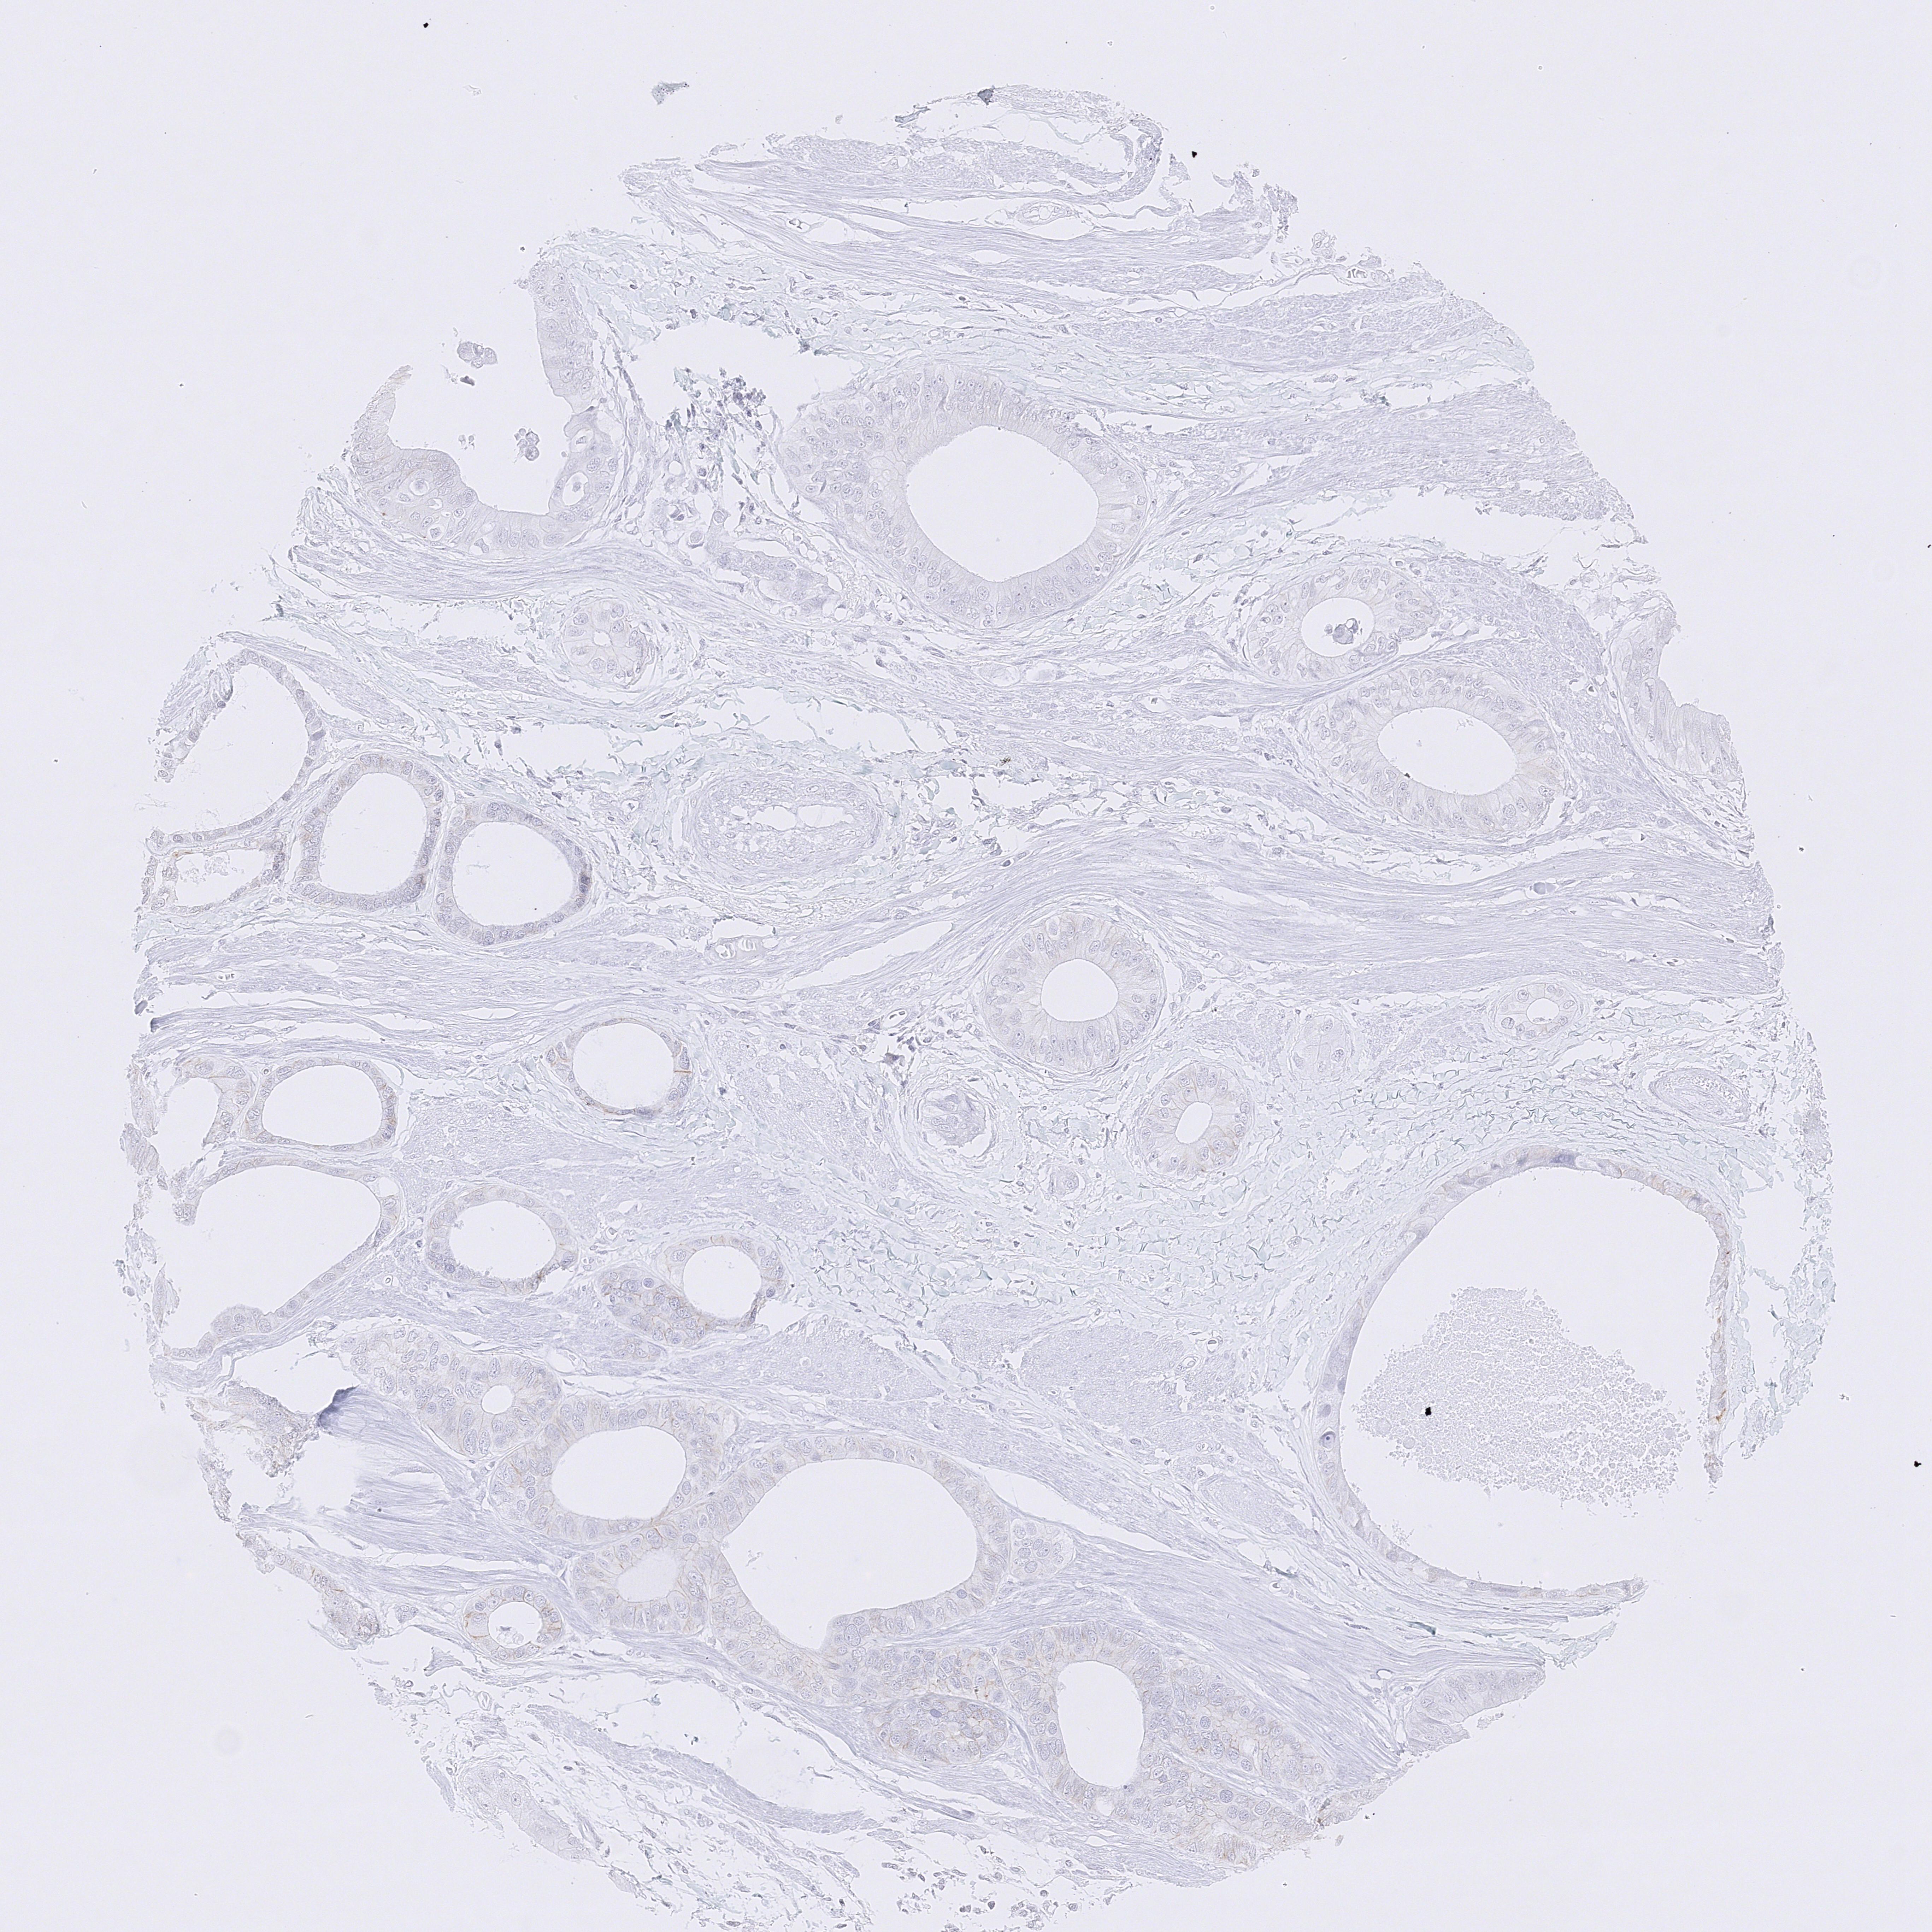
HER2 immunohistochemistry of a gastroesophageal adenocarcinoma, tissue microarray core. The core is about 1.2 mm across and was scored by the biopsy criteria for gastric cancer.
IHC score 0, negative.